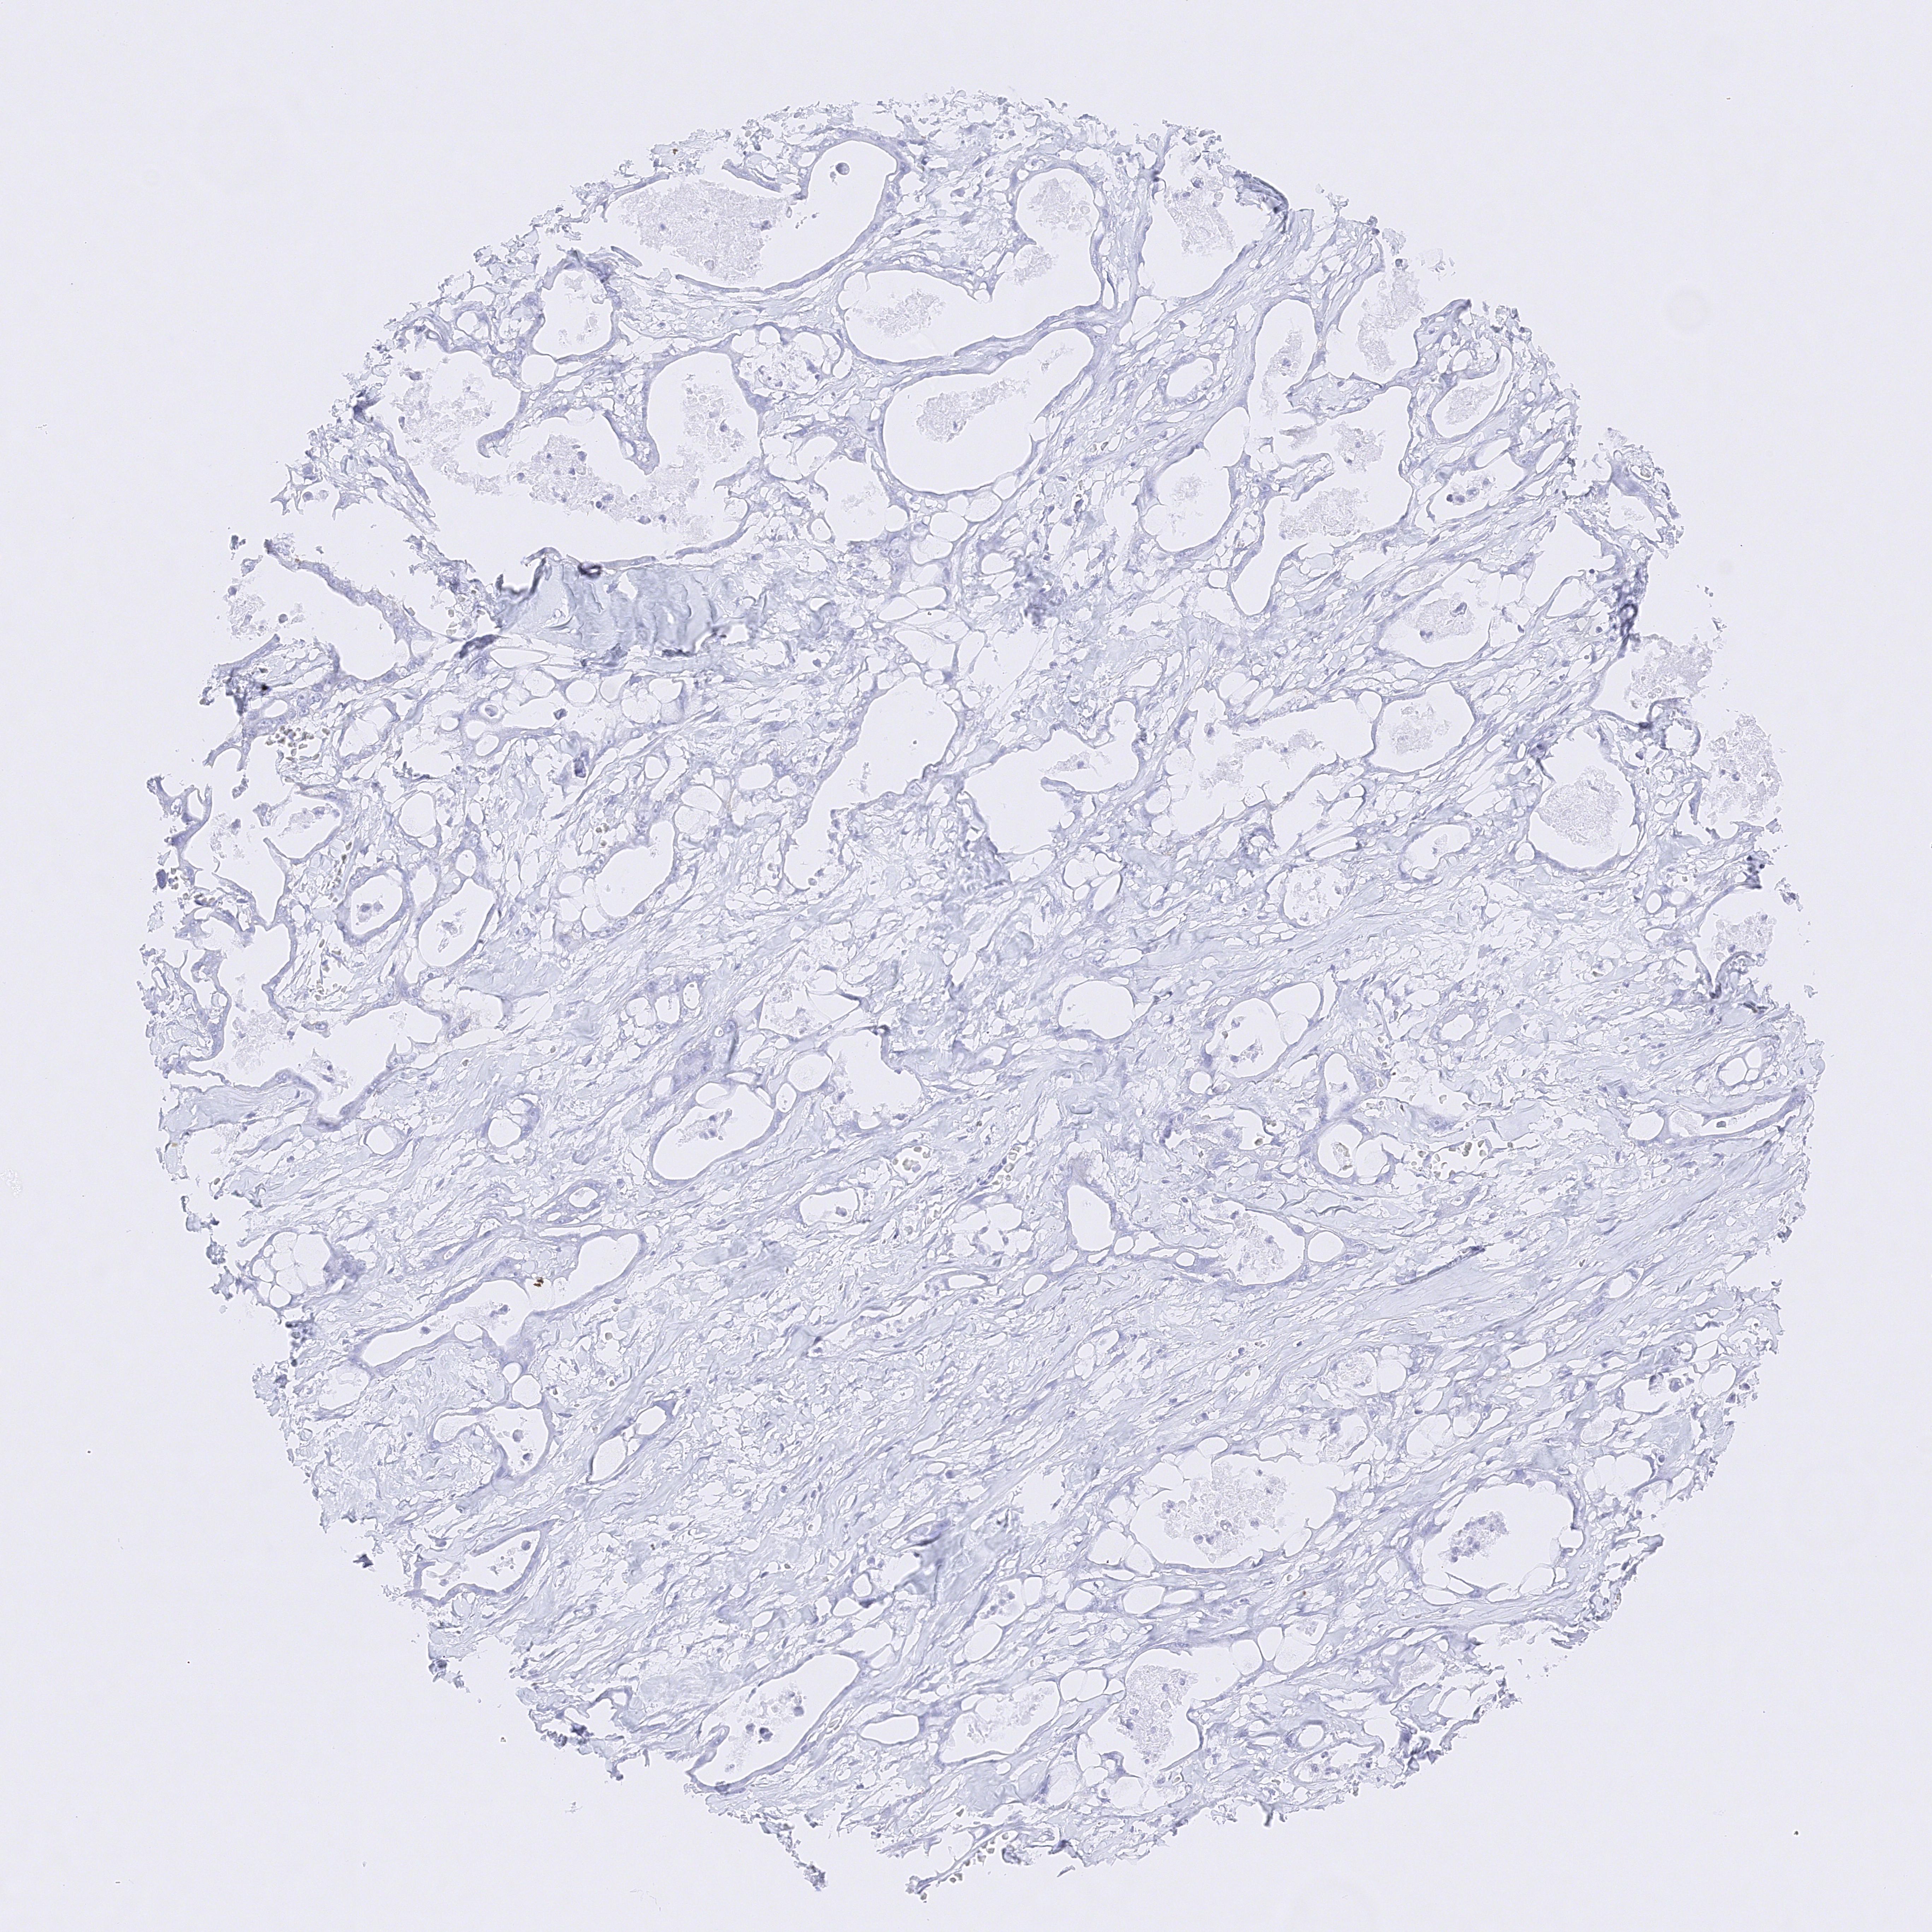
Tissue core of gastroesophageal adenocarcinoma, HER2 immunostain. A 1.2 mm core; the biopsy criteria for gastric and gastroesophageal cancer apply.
IHC score 0, defined as no membrane staining, or staining in fewer than 5 tumor cells. The result is negative.